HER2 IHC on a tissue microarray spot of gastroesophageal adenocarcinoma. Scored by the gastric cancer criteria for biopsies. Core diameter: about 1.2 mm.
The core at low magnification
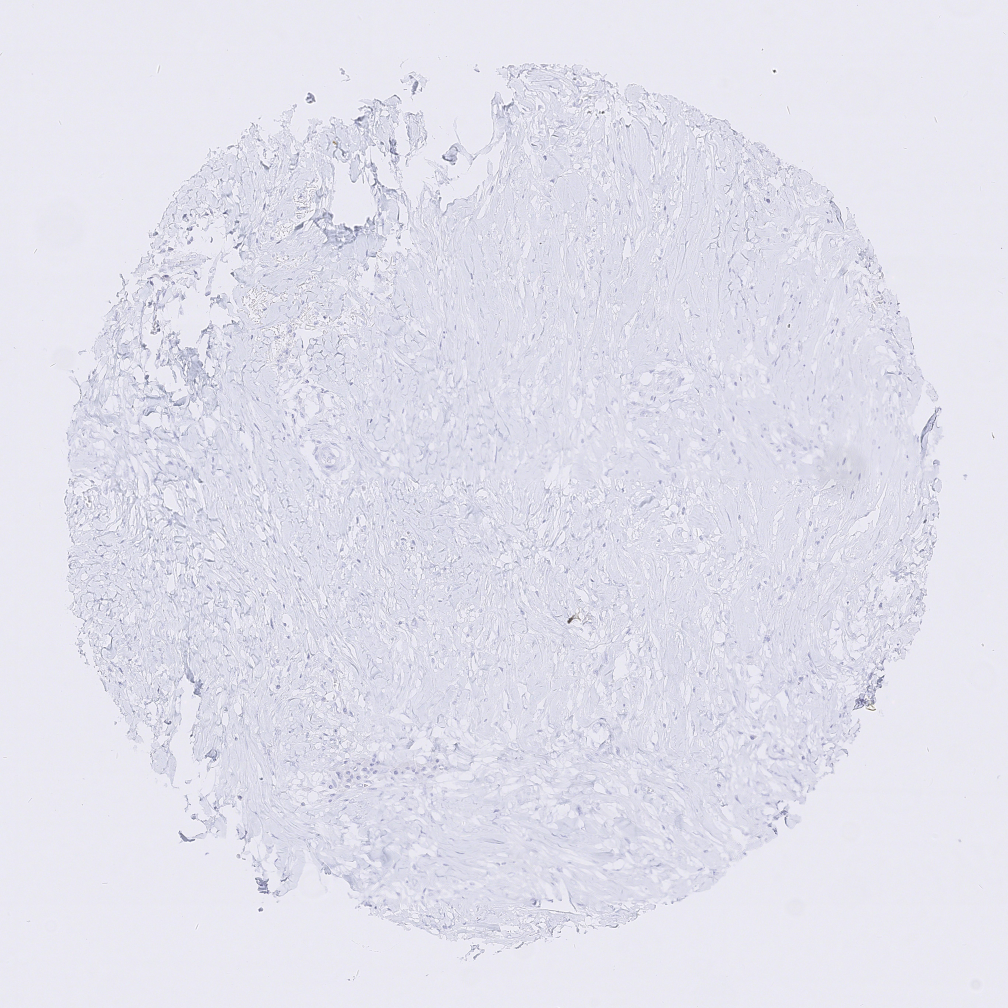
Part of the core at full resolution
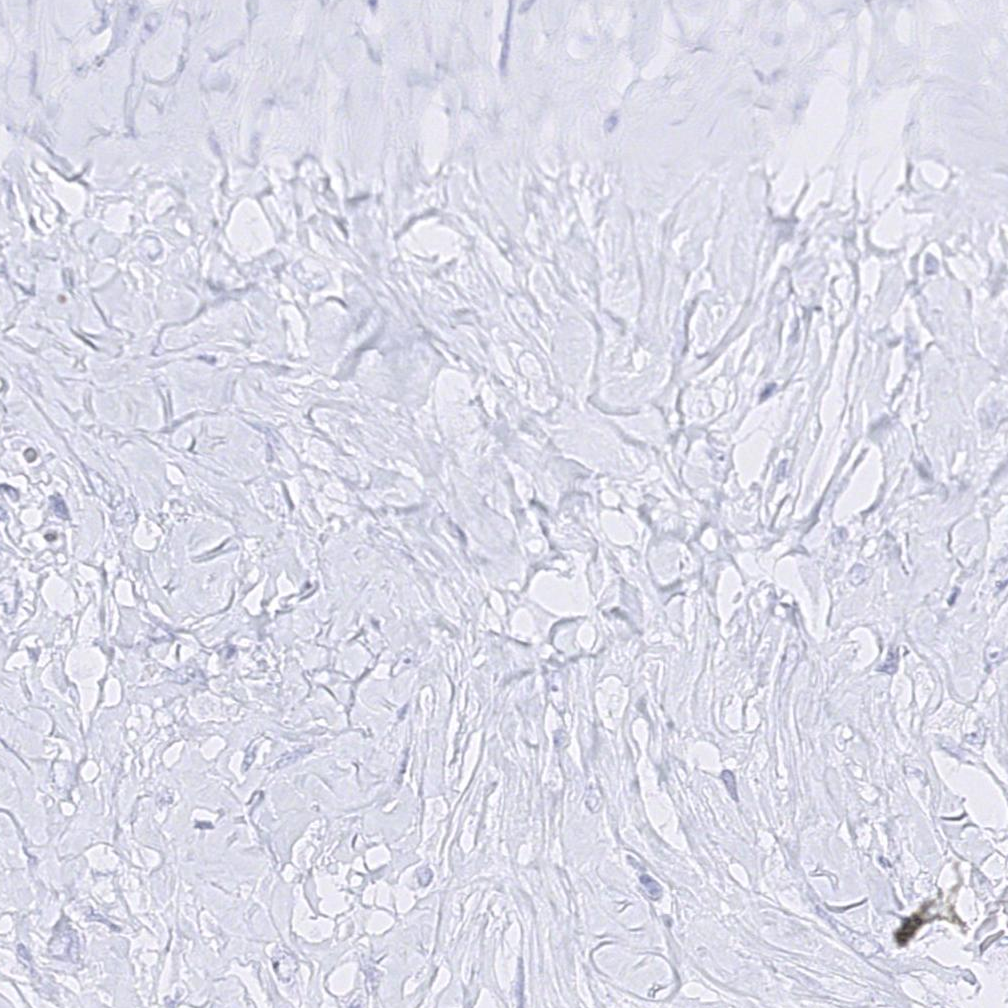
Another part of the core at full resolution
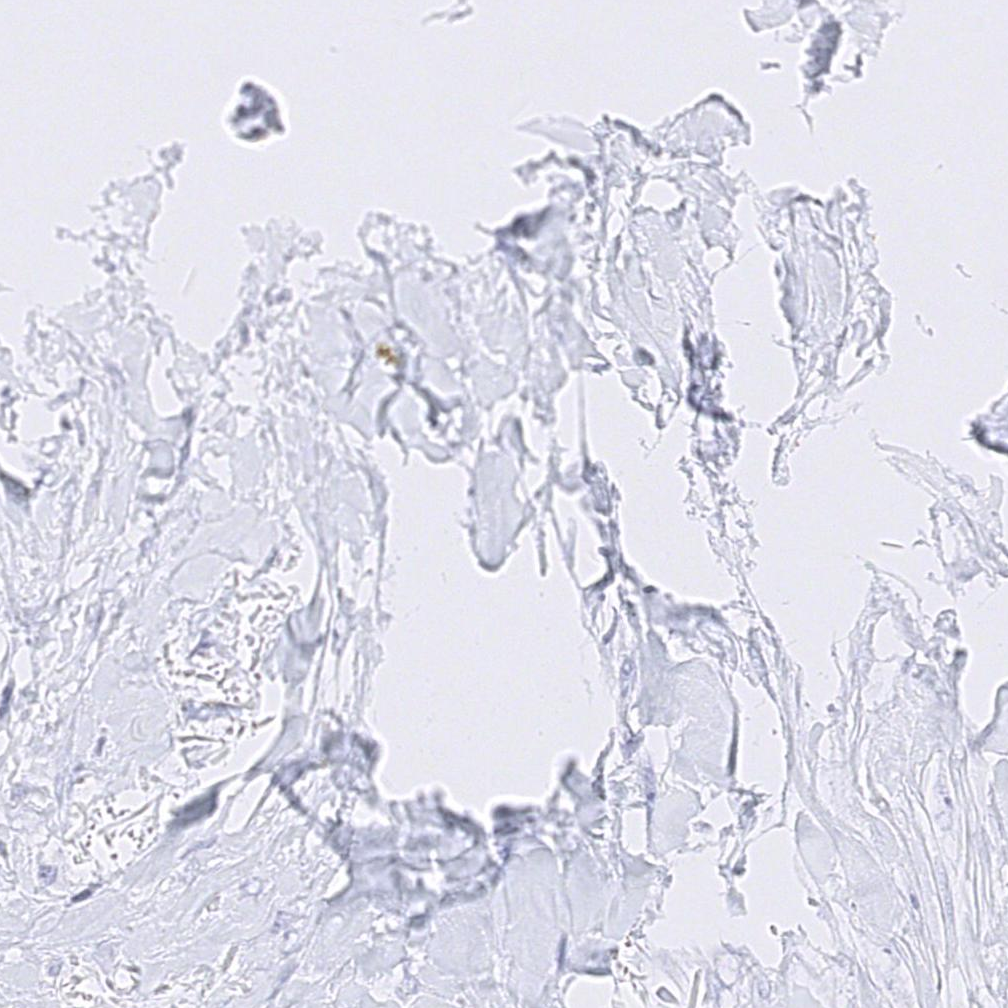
HER2 score 0, defined as no membrane staining, or staining in fewer than 5 tumor cells. The result is negative.